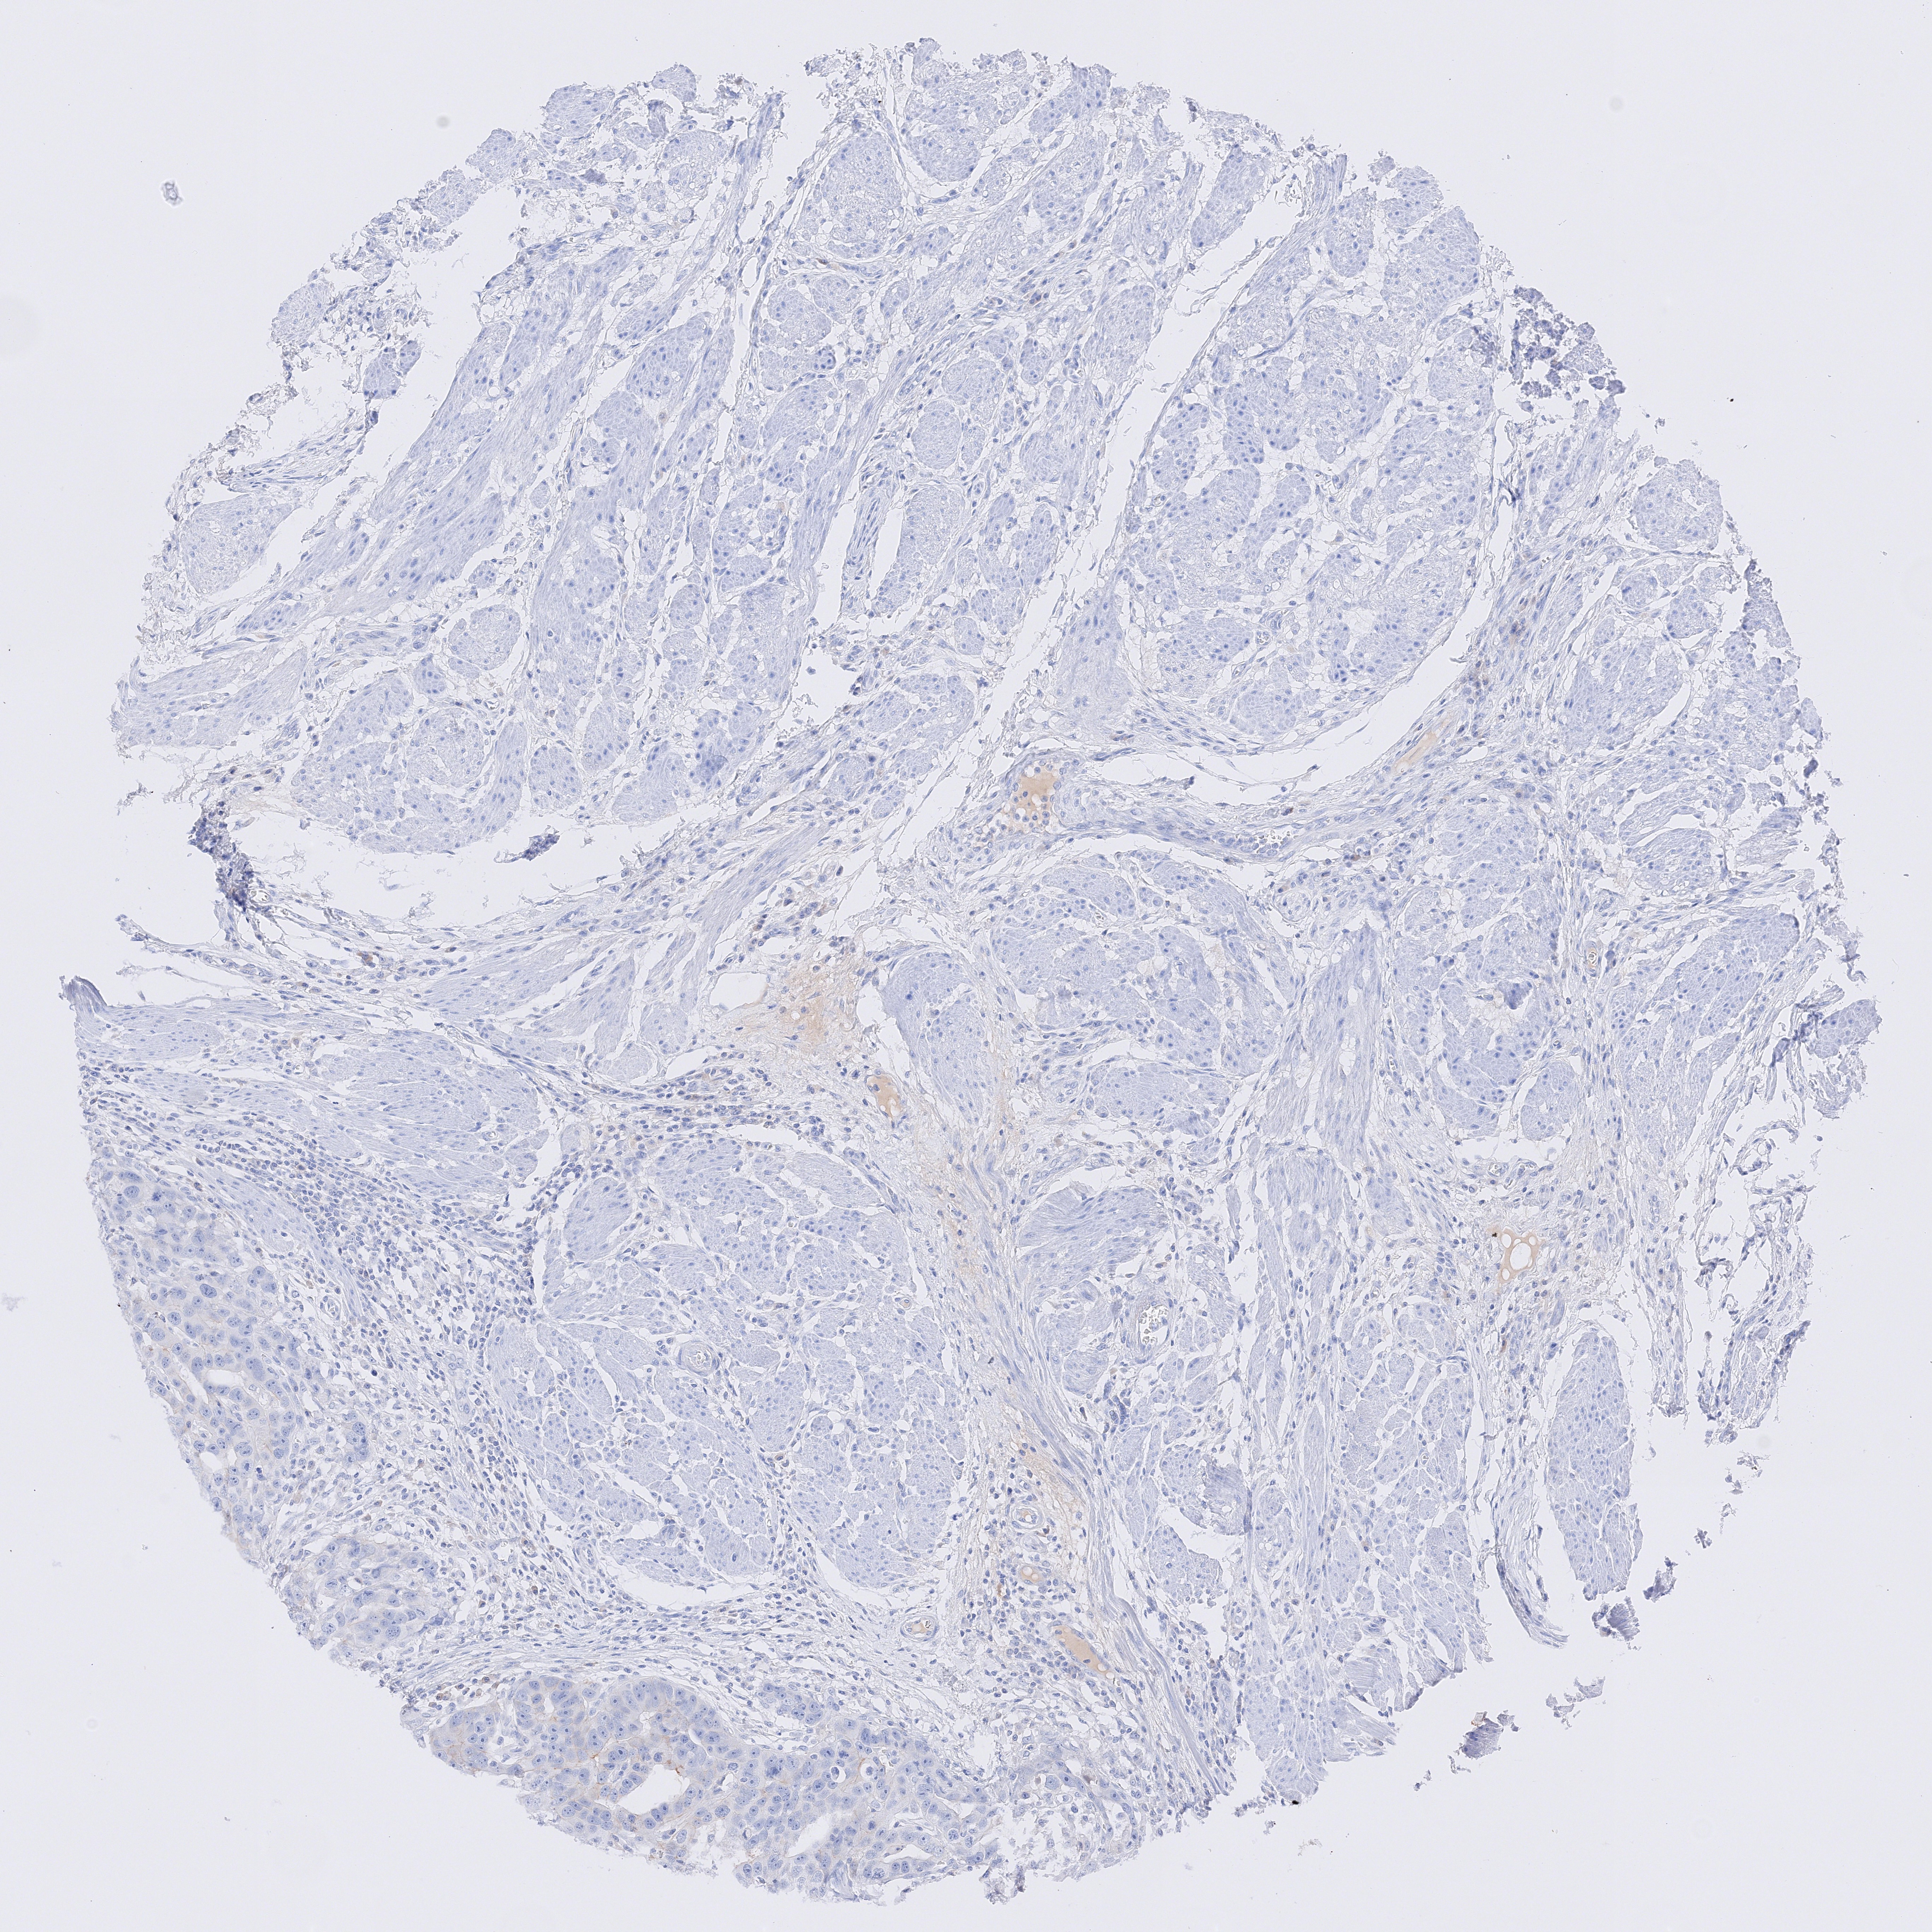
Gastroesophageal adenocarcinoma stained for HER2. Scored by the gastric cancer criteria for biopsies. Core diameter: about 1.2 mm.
This core's HER2 status is negative.